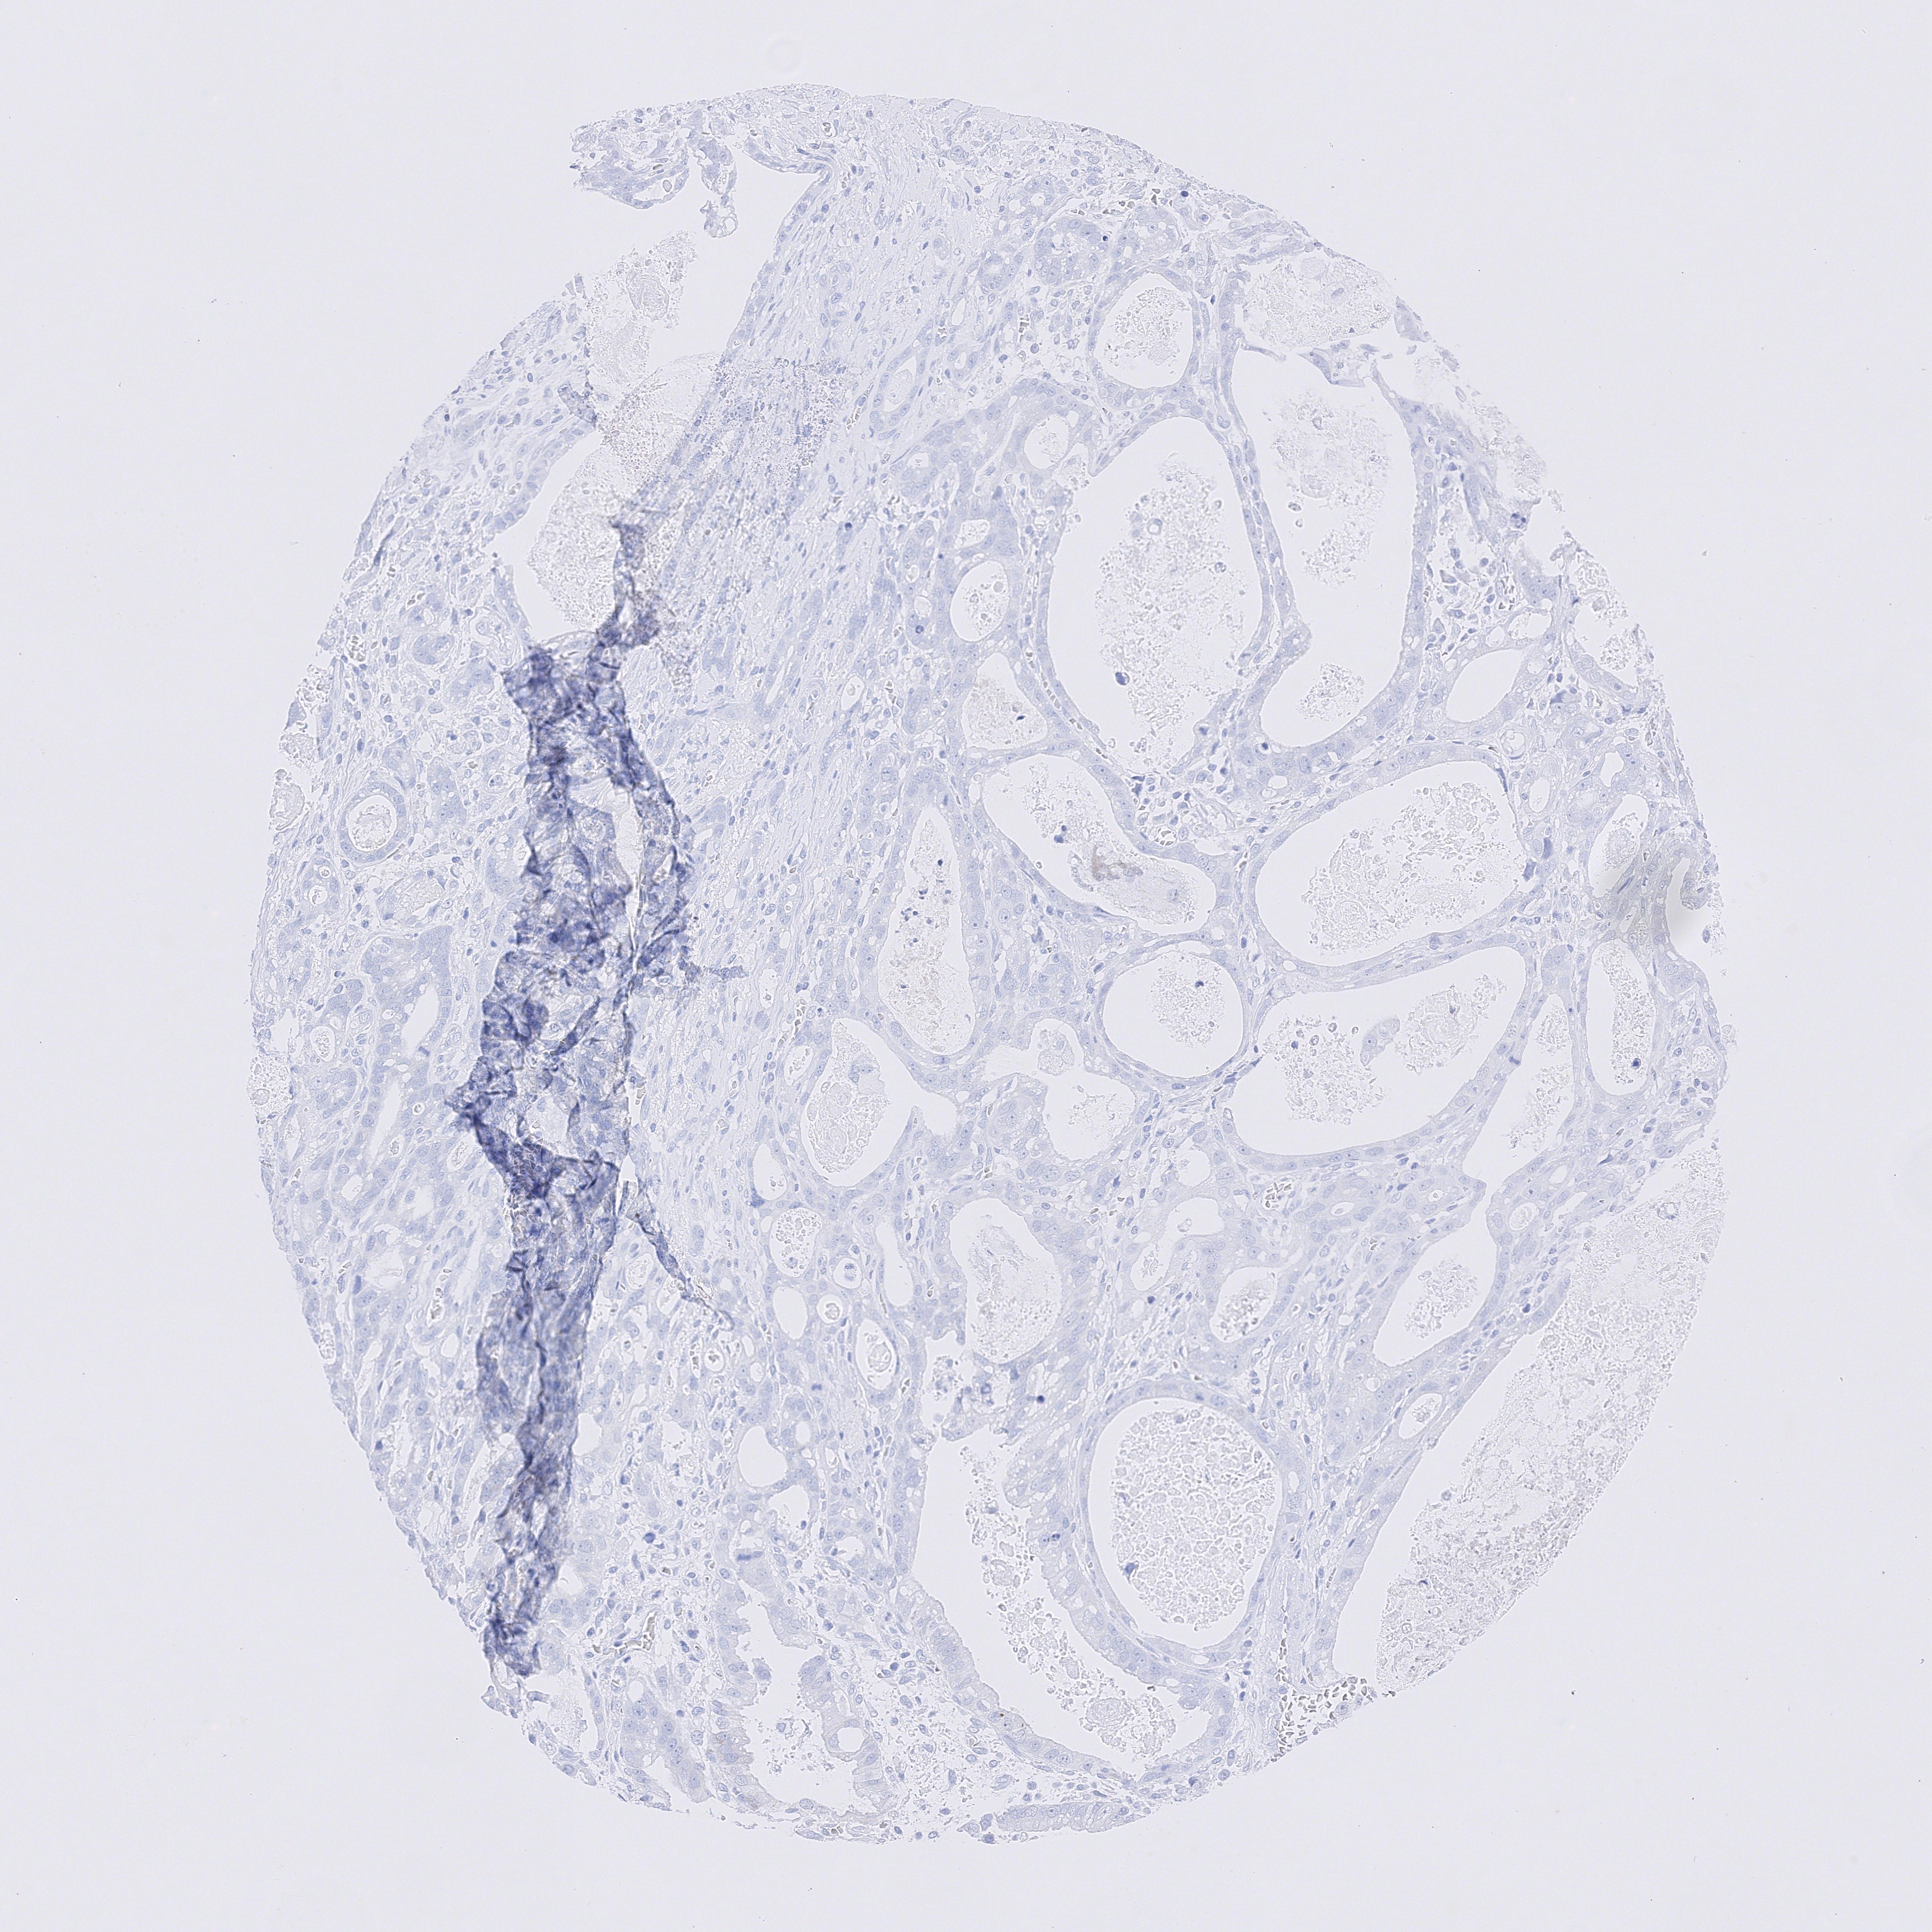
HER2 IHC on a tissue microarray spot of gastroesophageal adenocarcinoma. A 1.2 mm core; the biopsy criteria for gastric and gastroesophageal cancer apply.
IHC score: 0
Interpretation: negative